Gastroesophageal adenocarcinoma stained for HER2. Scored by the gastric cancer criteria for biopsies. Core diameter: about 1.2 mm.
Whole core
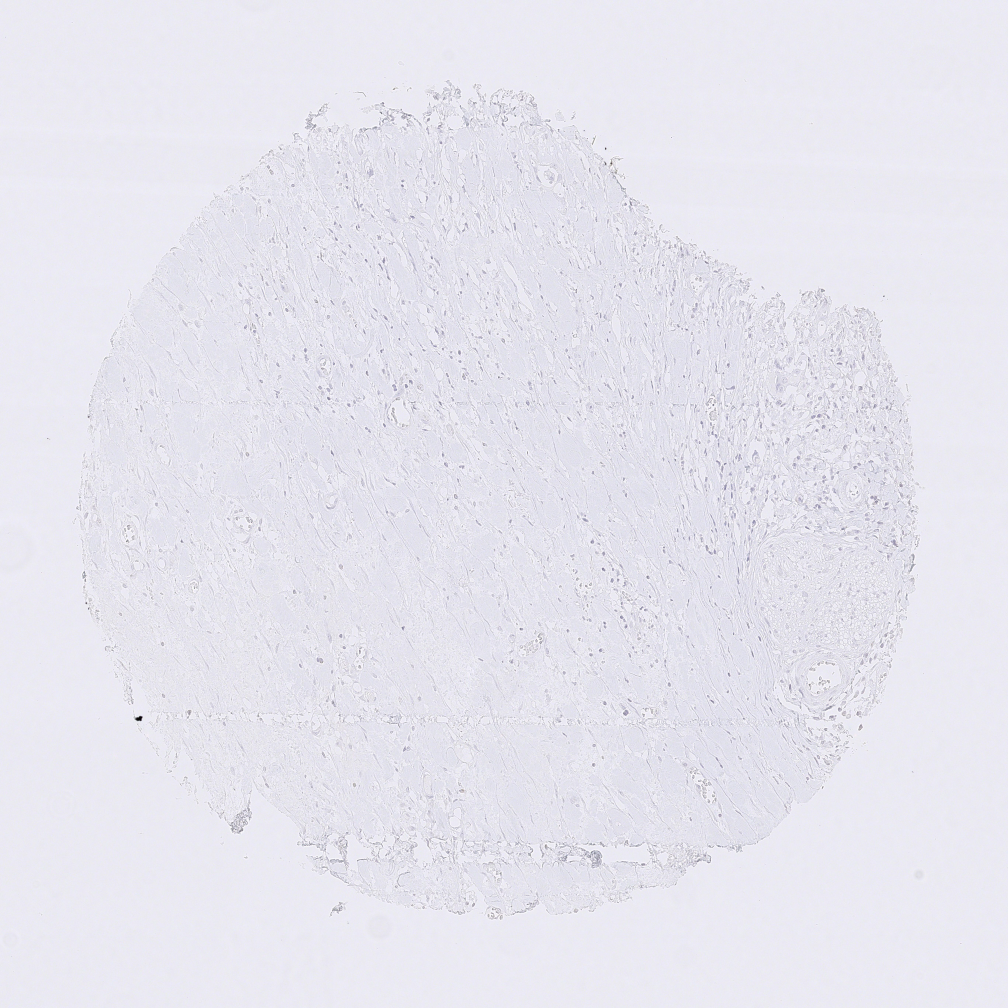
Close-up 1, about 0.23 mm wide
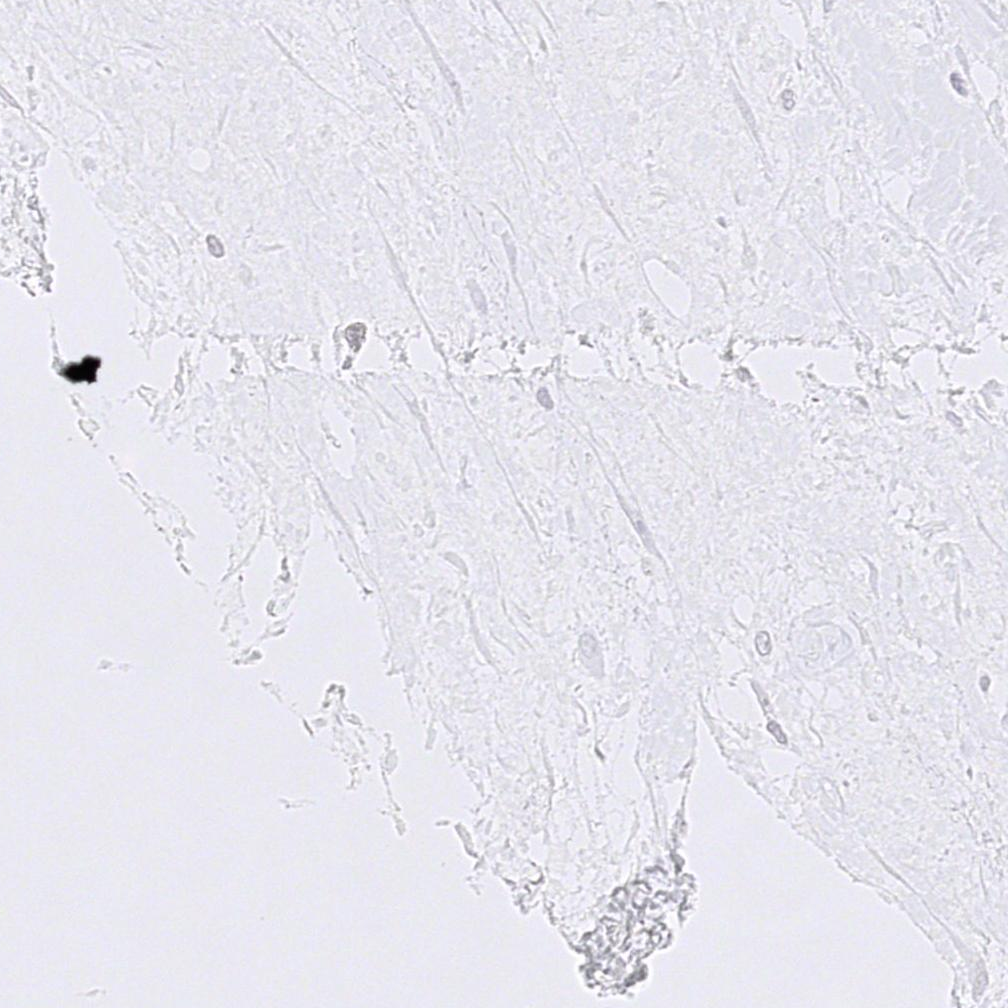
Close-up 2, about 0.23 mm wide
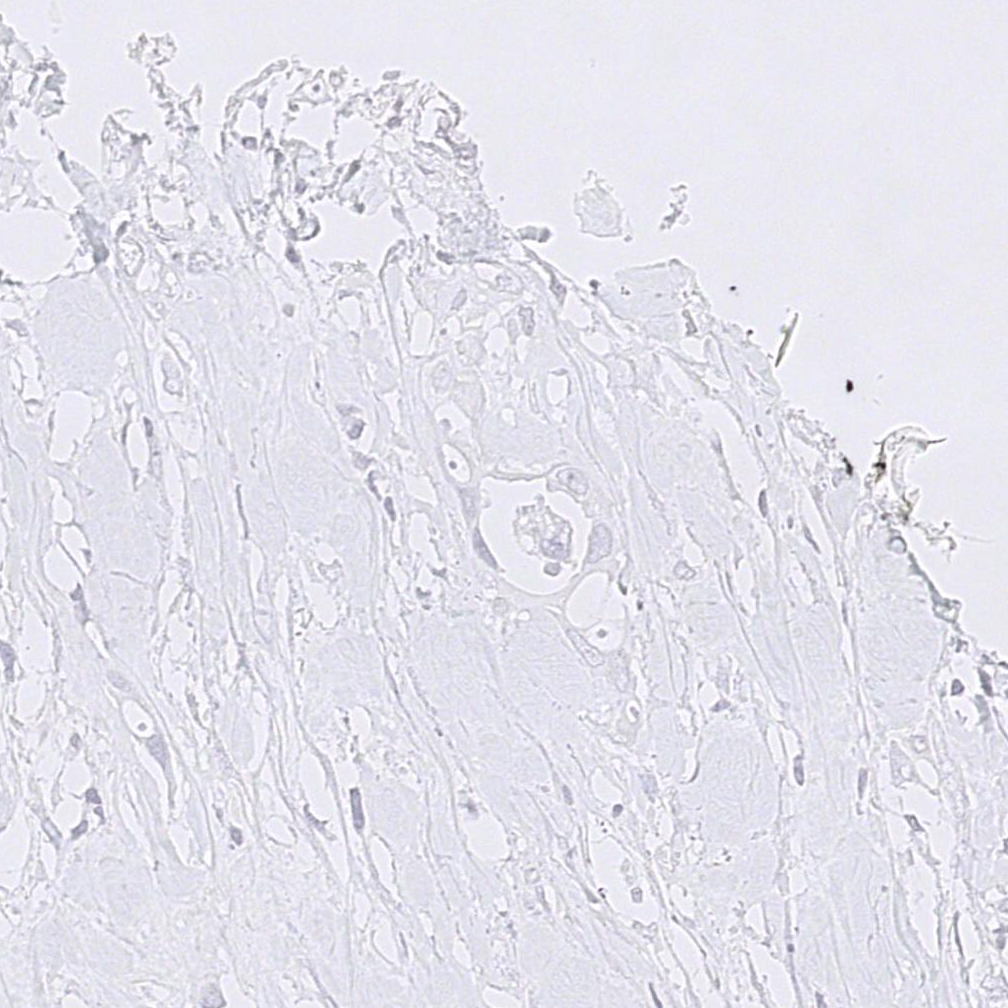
{"her2_score": "0", "interpretation": "negative"}